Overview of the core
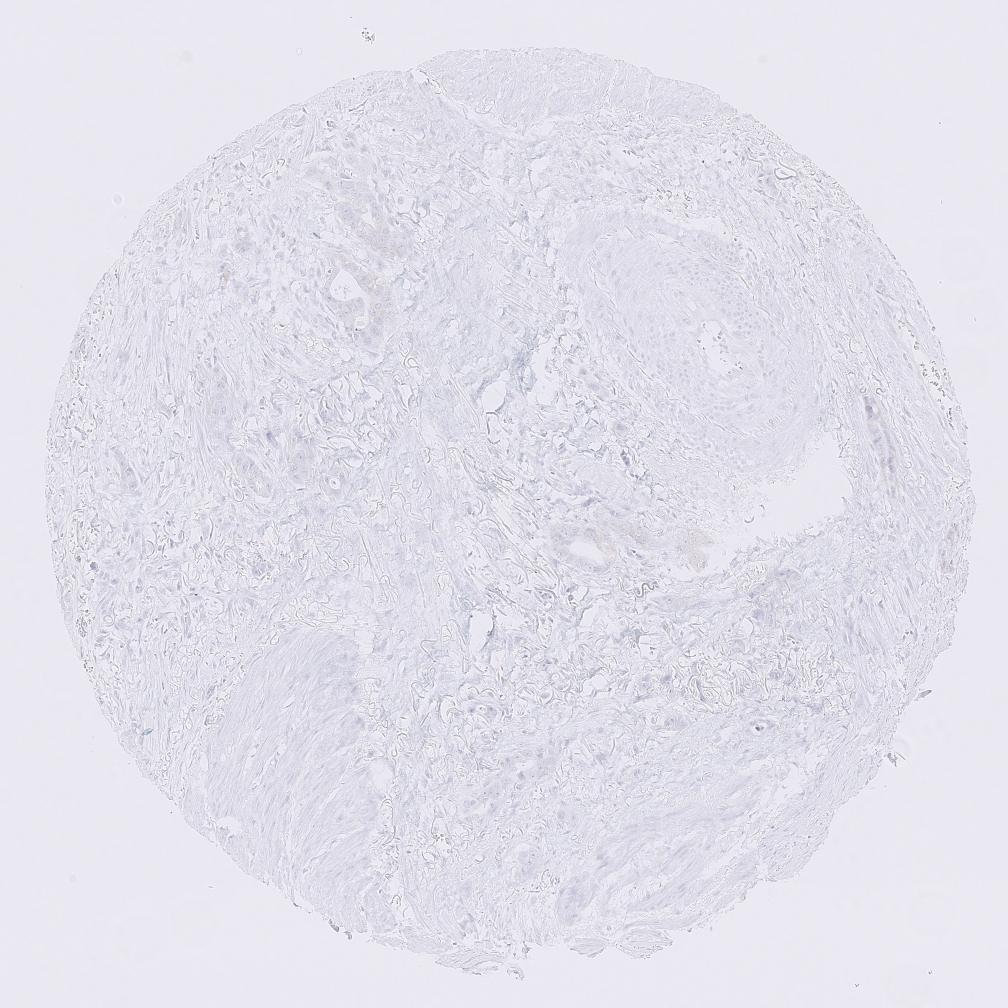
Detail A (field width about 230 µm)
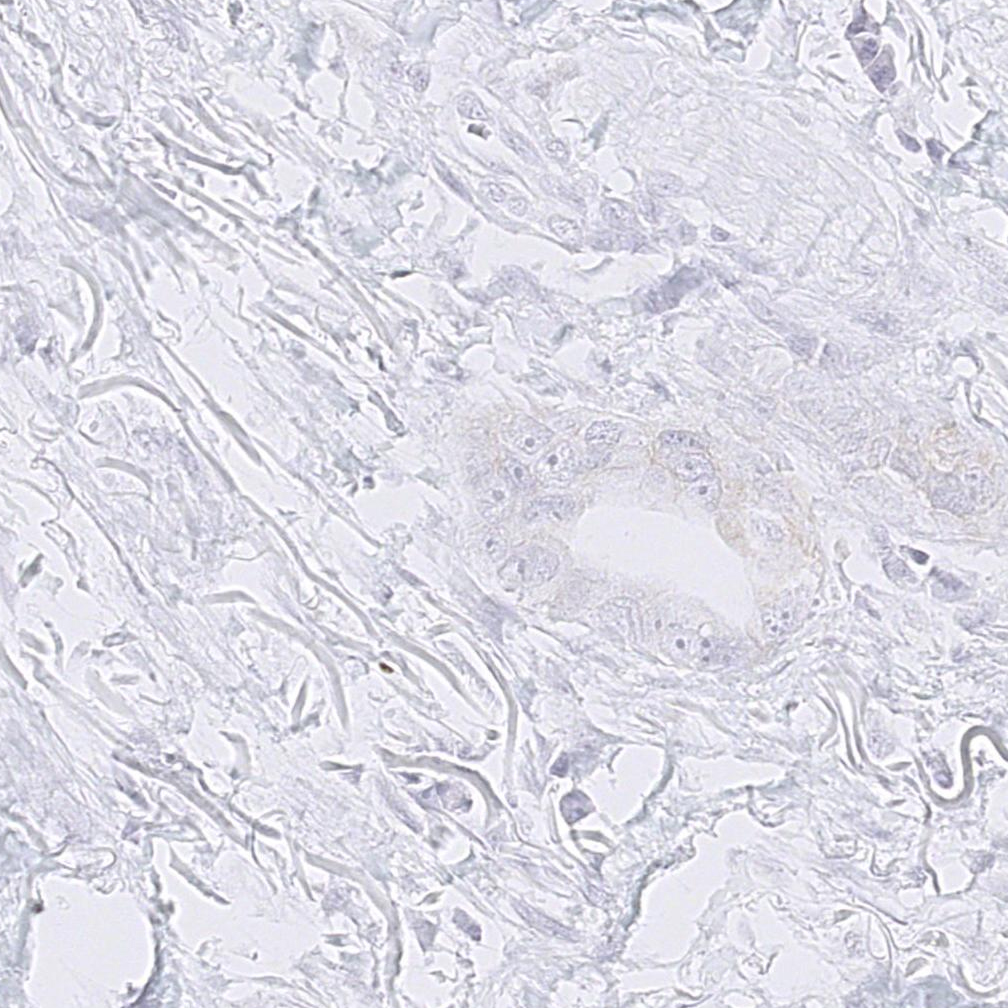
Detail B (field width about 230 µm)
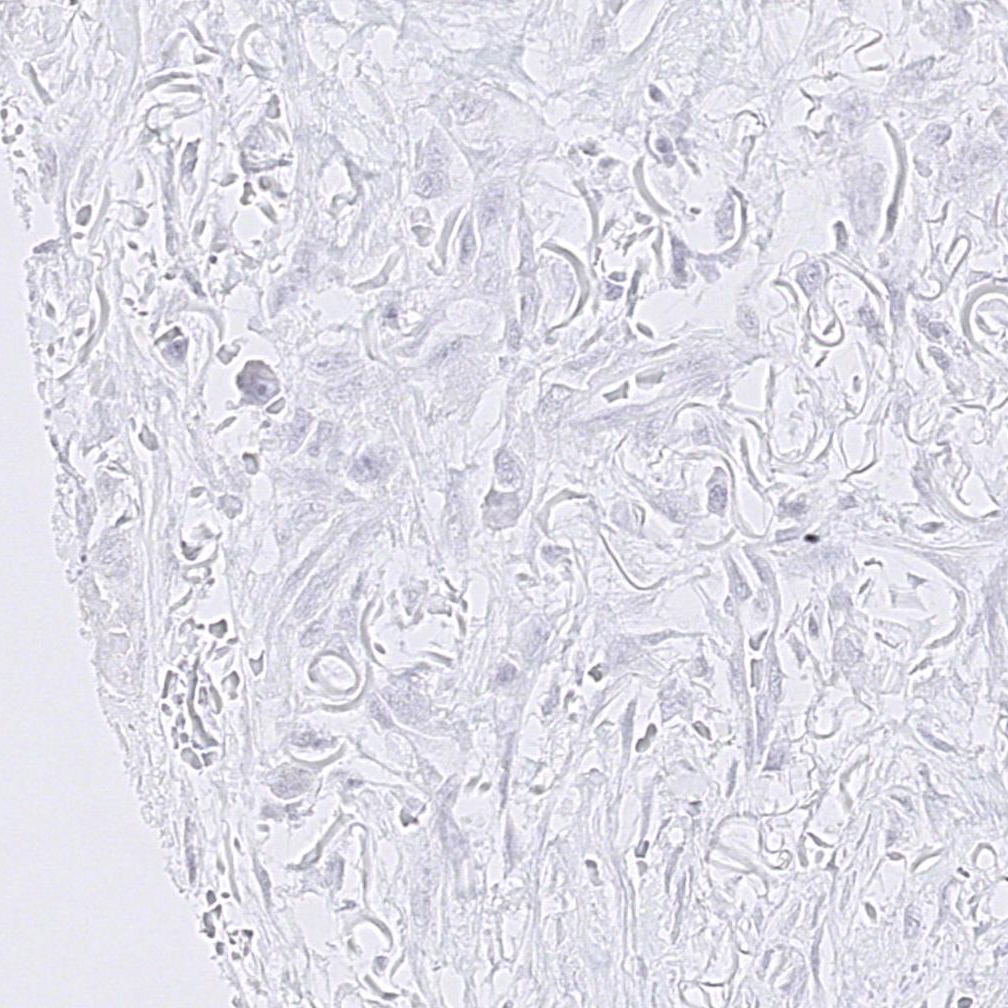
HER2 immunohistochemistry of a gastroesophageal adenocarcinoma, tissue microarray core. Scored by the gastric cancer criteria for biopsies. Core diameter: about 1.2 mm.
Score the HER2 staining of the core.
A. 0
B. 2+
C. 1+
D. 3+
A. 0